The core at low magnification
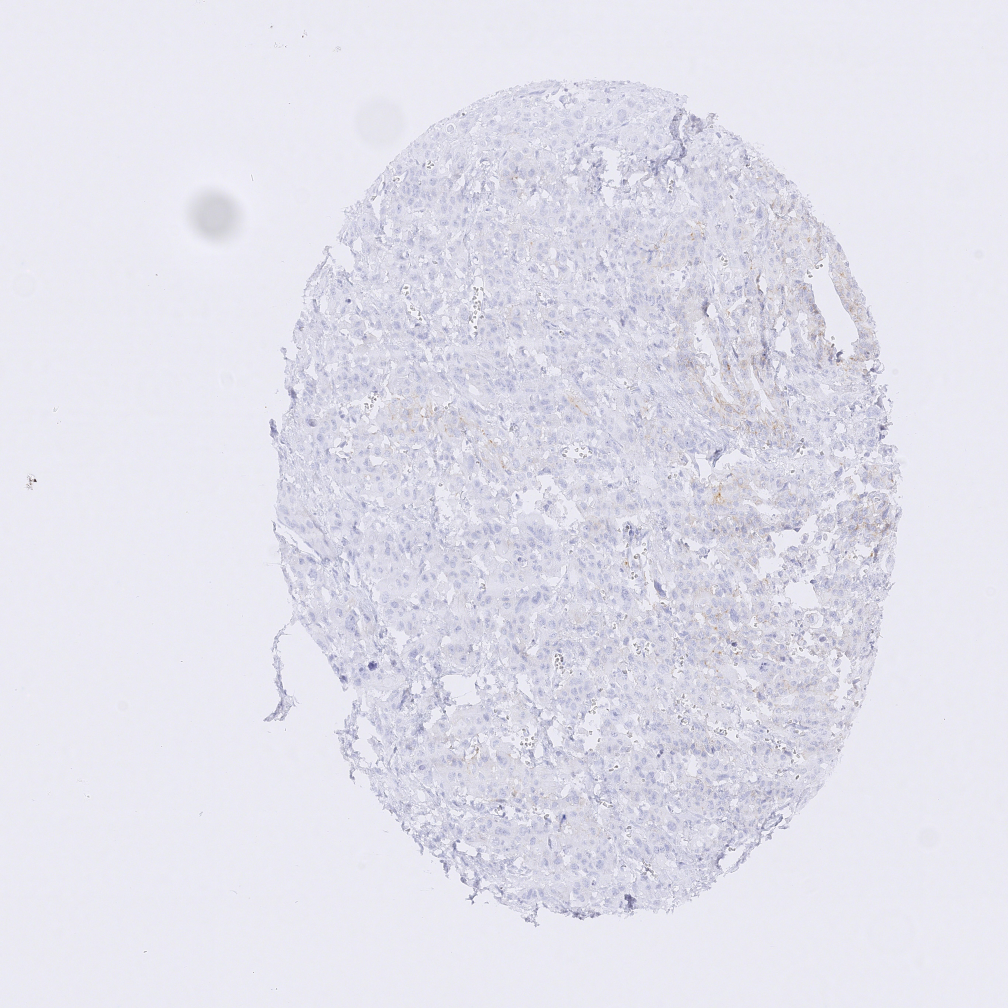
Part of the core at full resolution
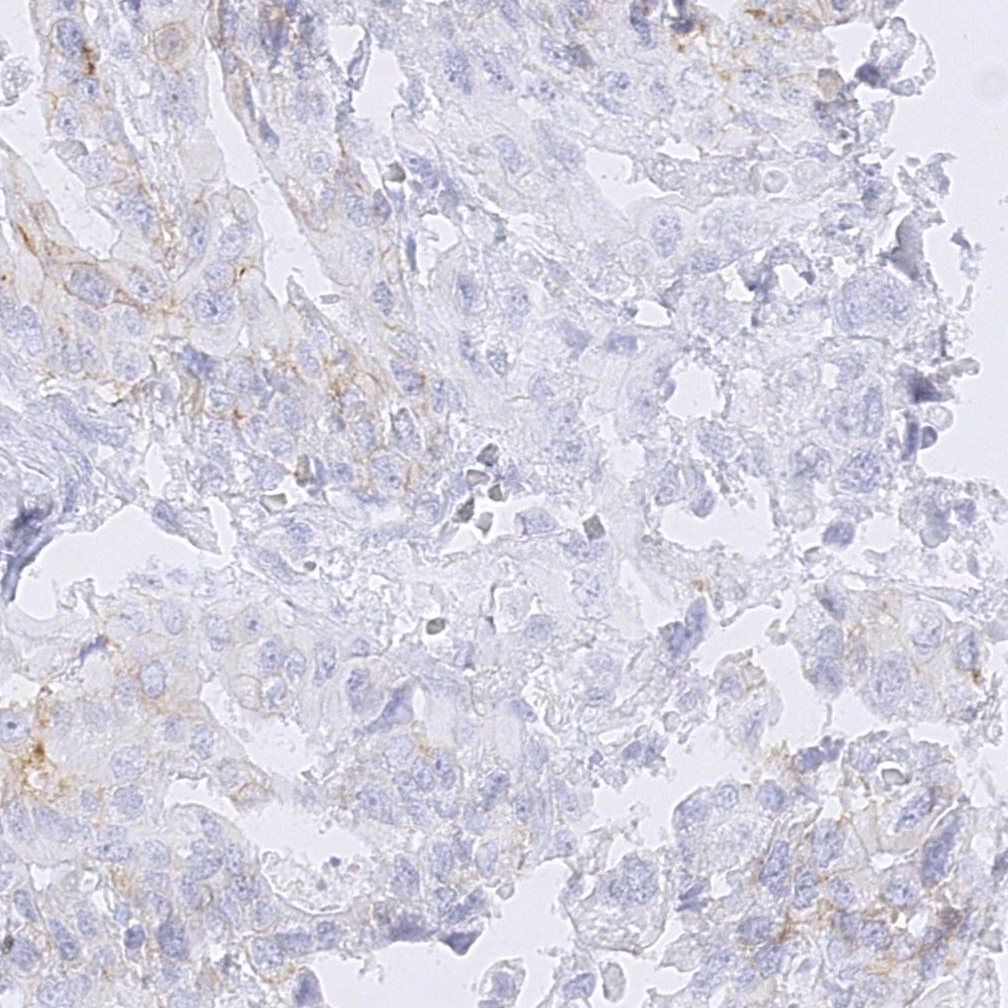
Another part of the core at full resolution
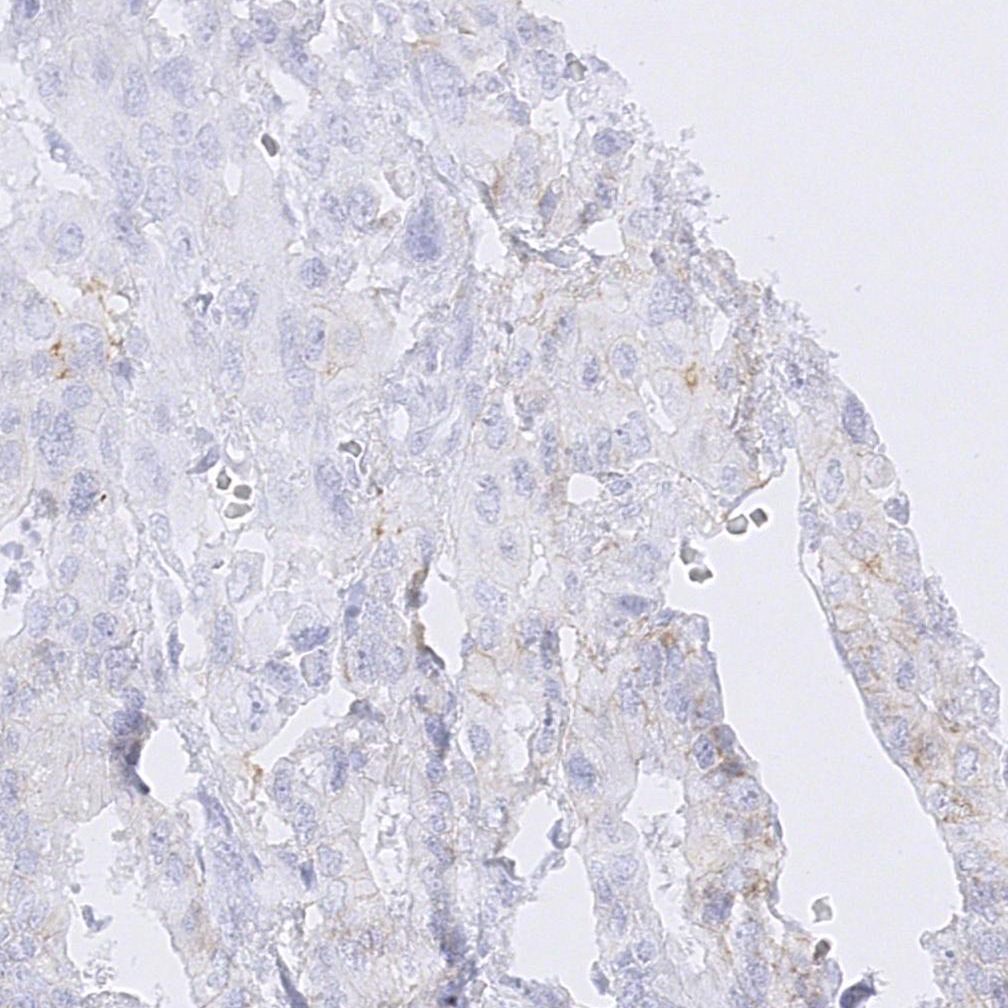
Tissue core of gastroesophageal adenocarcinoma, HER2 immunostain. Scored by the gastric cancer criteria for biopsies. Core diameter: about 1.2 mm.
IHC score 0, negative.